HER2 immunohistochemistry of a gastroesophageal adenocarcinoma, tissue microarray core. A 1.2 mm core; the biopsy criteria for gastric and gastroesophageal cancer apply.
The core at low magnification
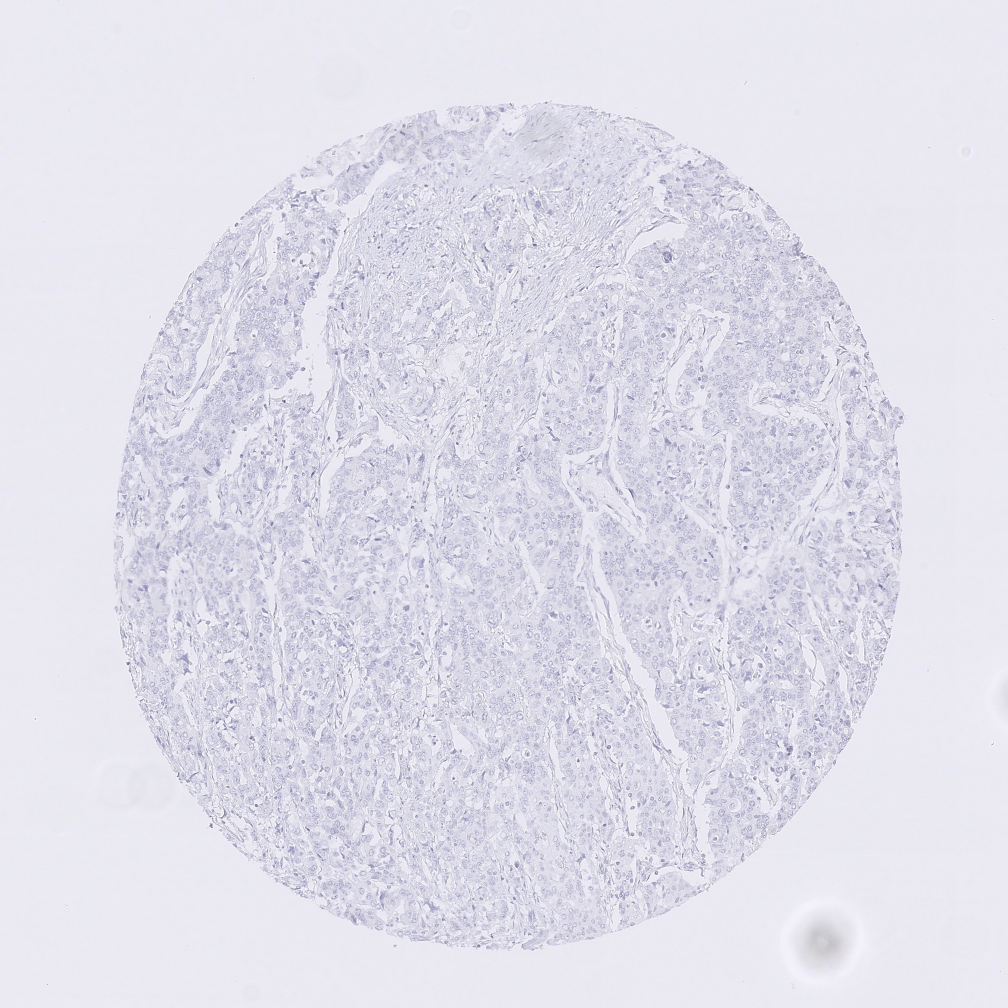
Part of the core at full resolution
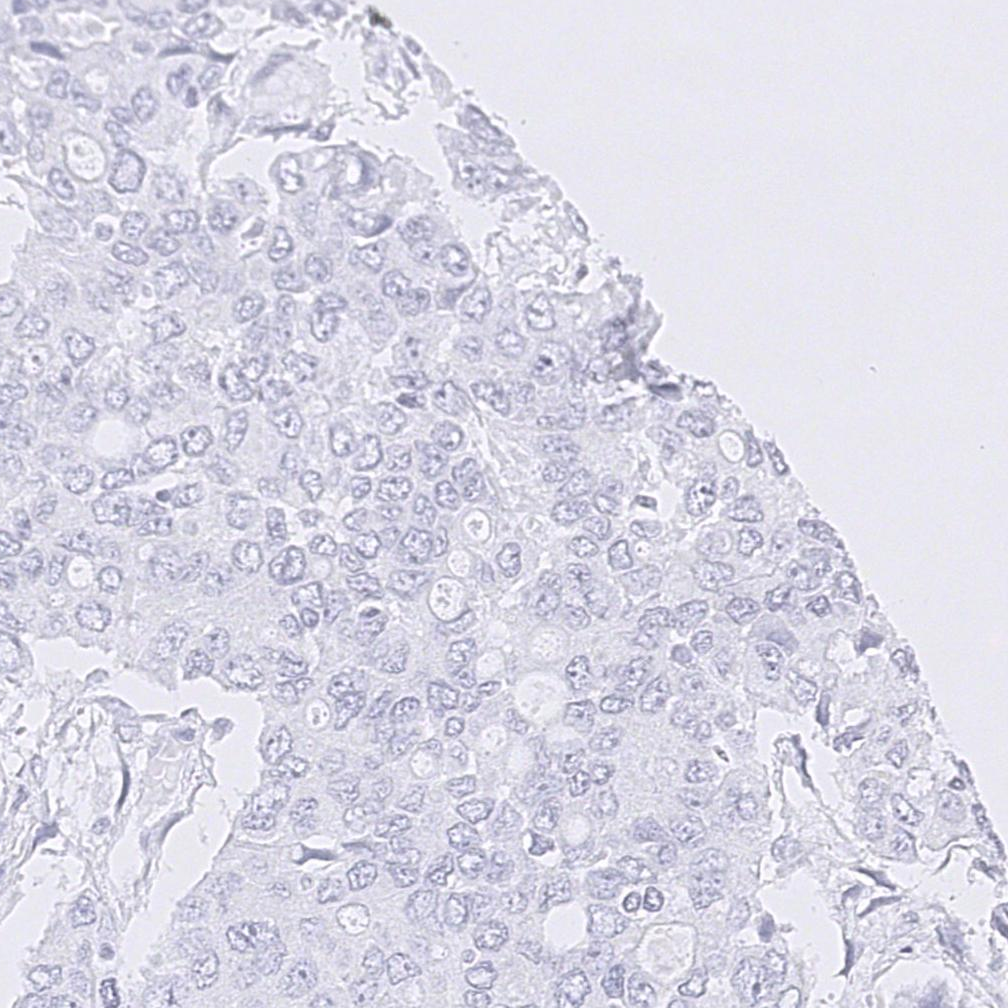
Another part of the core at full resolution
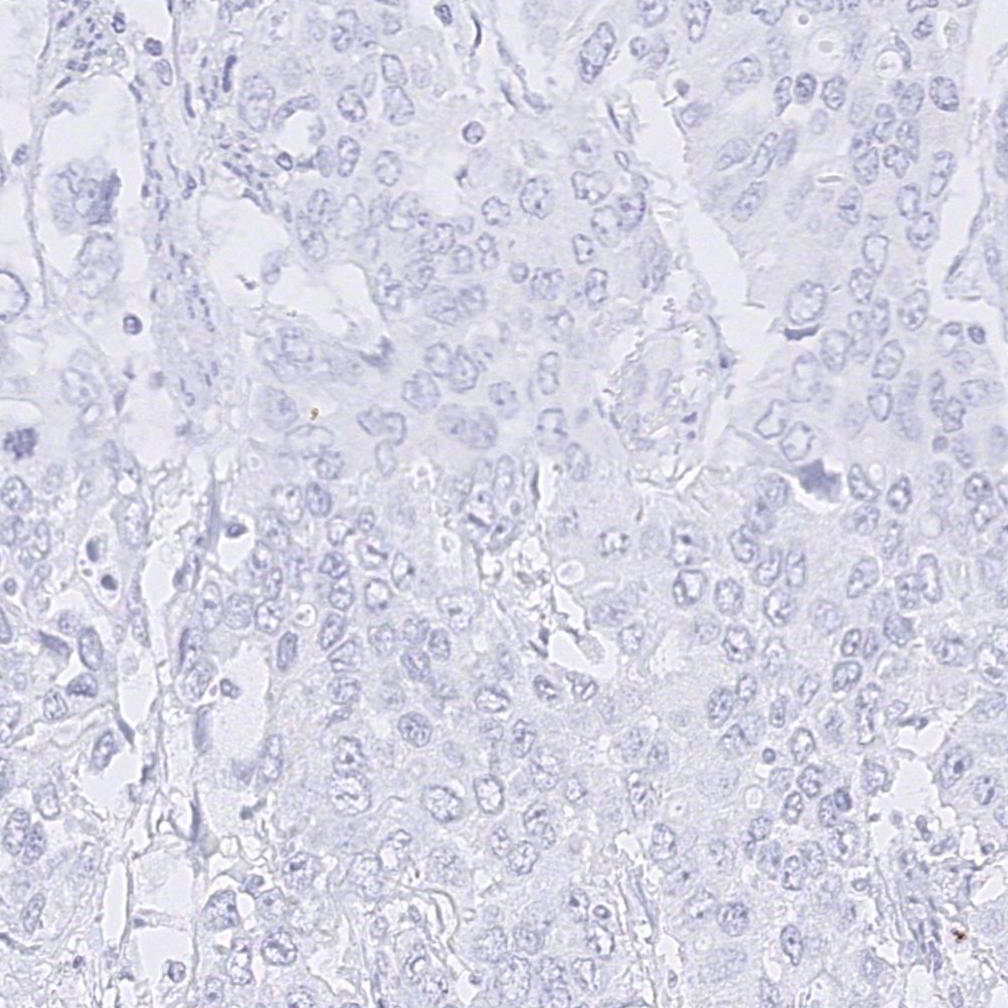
HER2 score: 0 (negative).